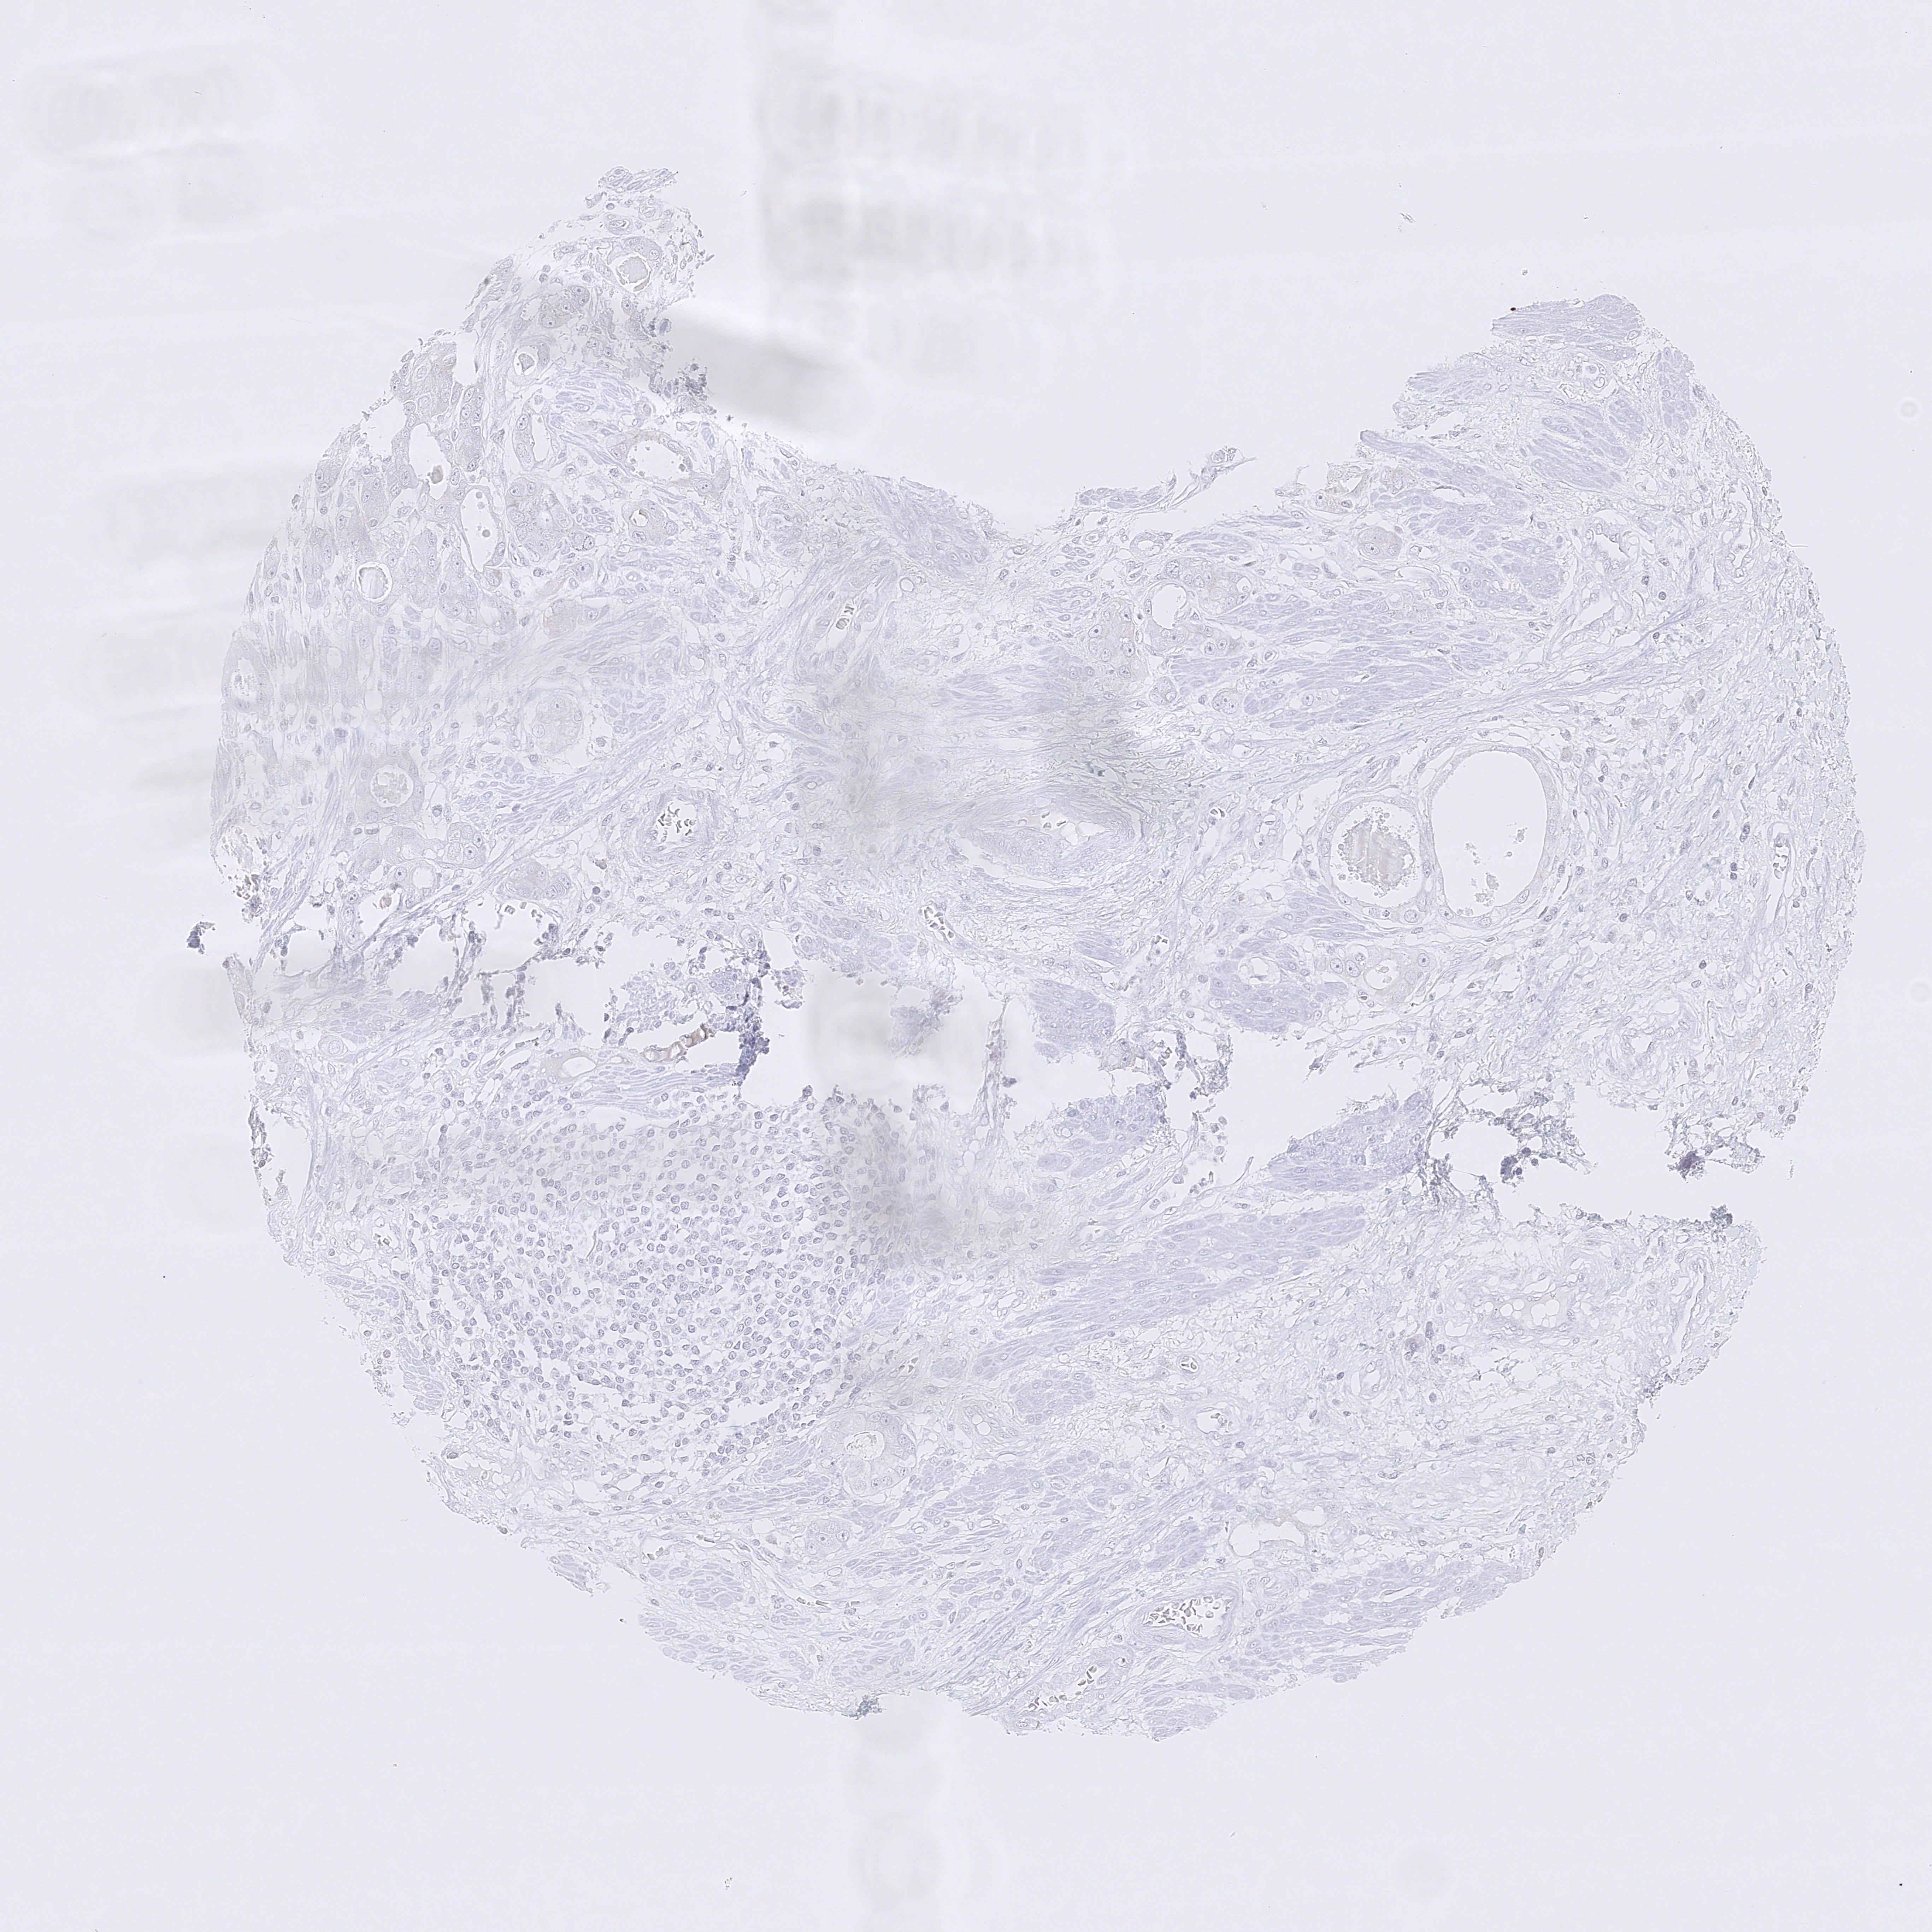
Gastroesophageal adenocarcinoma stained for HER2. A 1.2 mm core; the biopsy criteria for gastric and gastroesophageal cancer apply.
HER2 IHC score: 0
Interpretation: negative